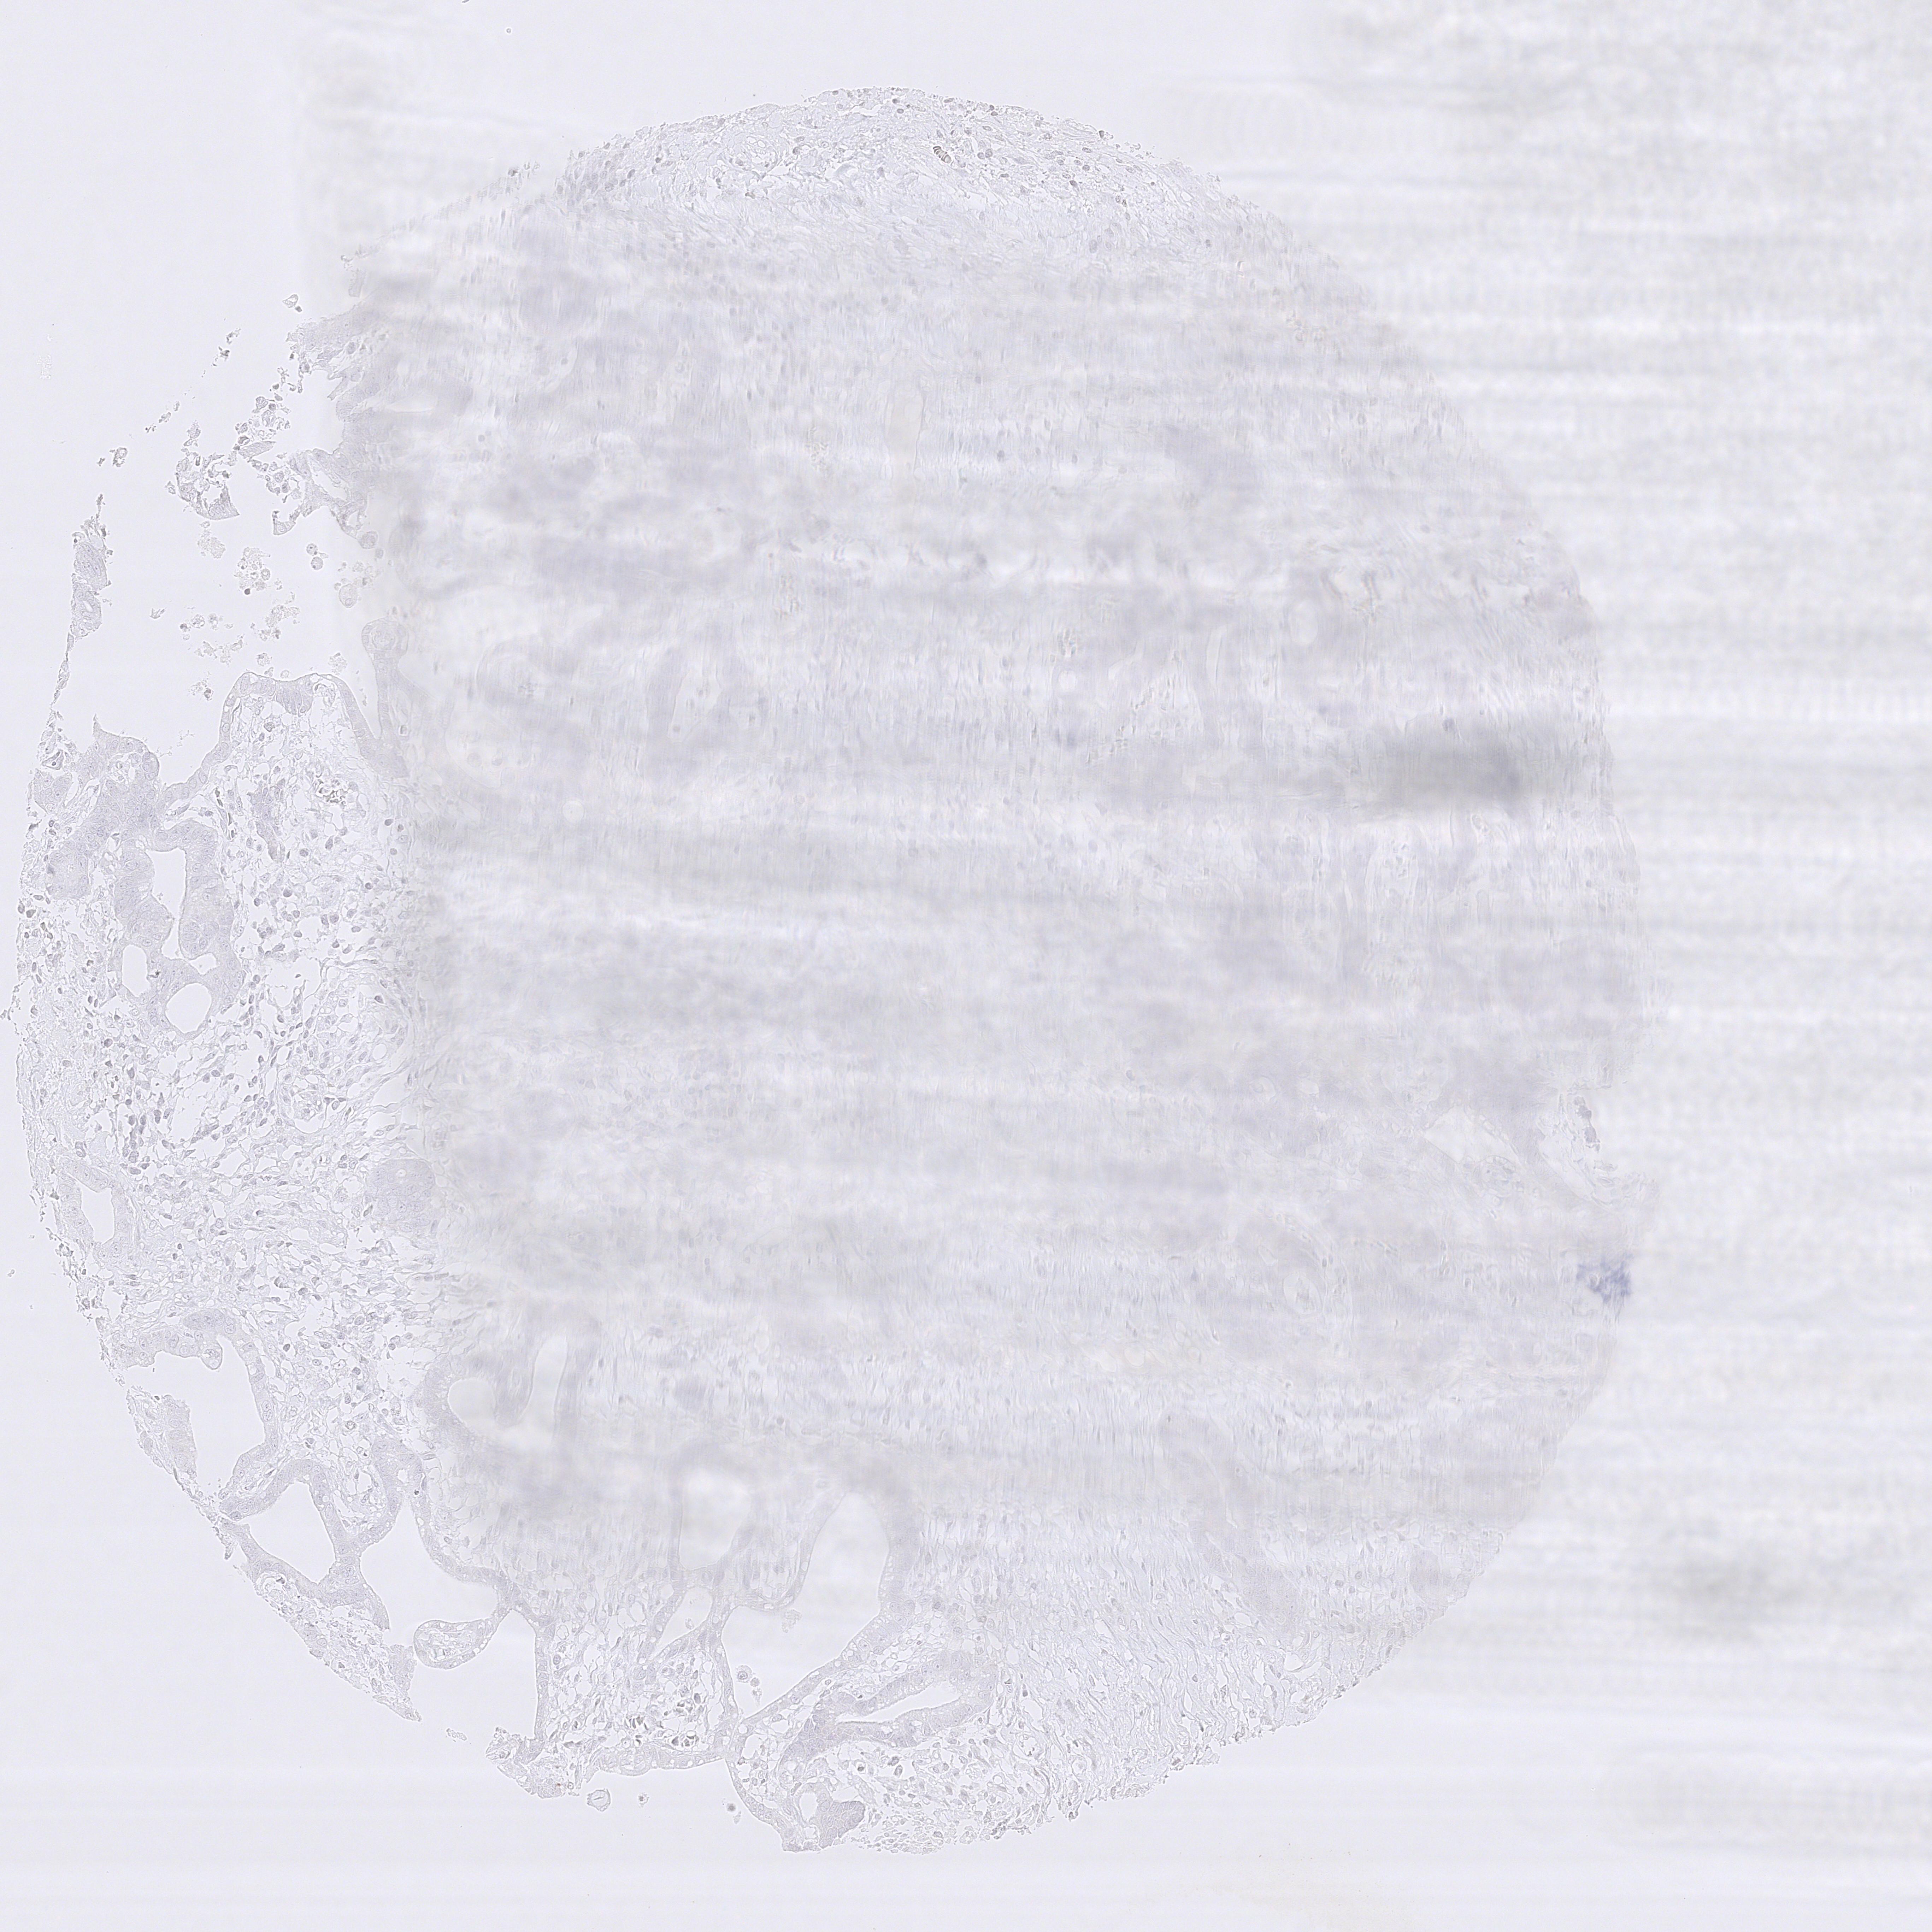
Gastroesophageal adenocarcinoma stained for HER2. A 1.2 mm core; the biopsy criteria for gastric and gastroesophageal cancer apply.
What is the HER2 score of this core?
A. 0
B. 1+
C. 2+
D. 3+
A. 0